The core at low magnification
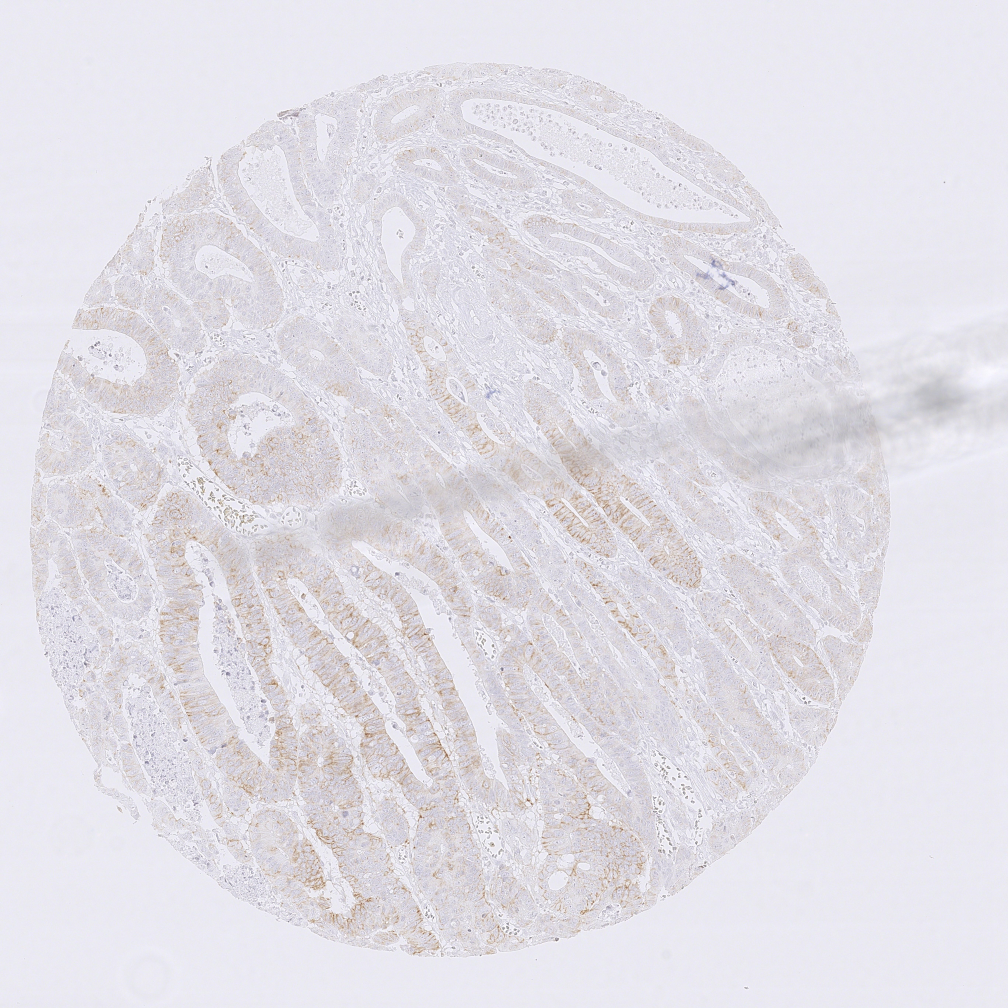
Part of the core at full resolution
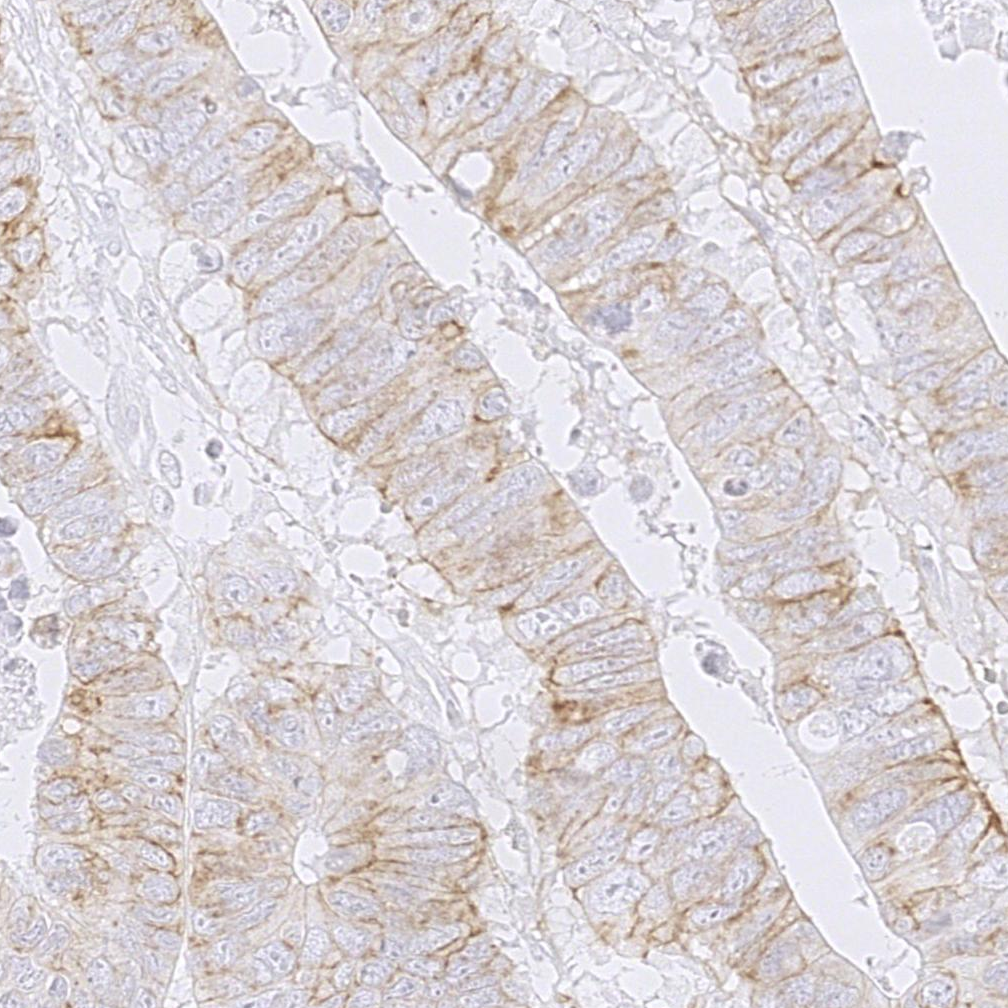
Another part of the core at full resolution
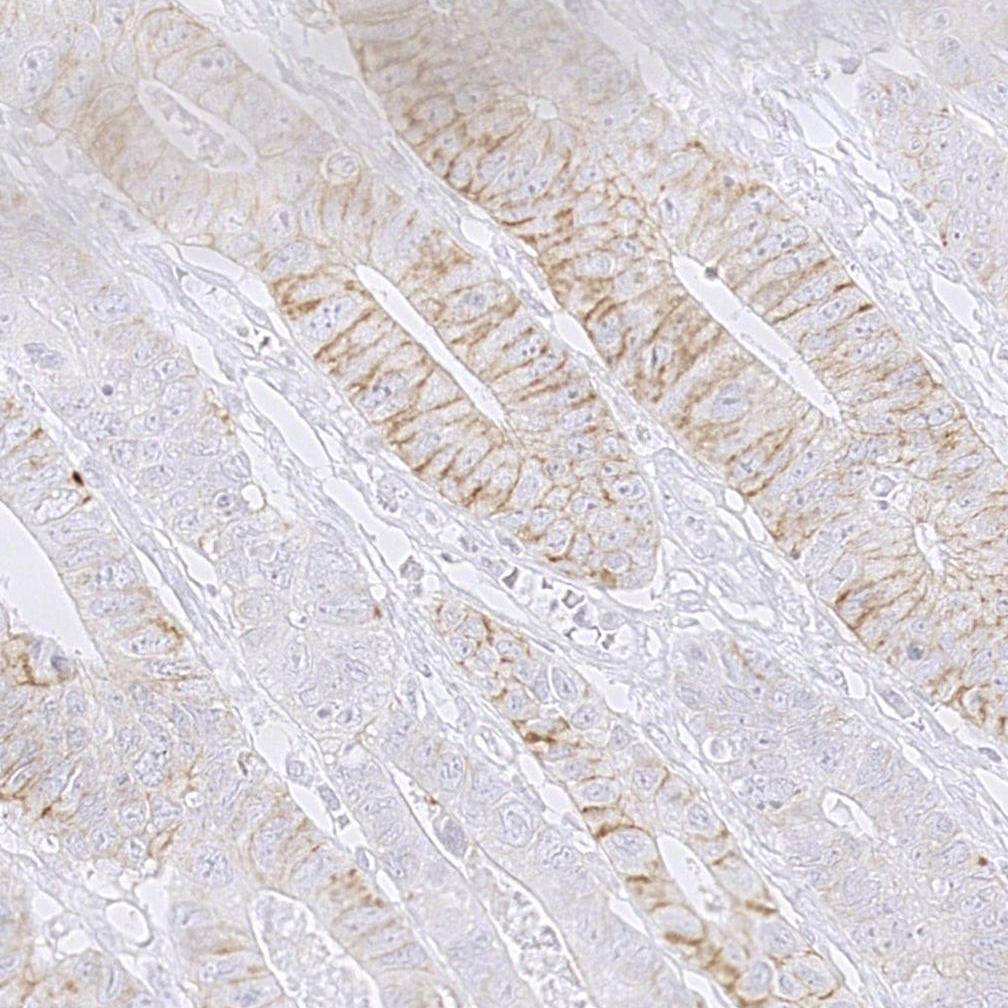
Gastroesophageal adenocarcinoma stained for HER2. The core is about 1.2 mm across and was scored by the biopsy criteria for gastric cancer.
Equivocal for HER2 by immunohistochemistry (score 2+).
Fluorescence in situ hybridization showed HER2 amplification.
IHC 2+ with this result gives a final HER2 status of positive.